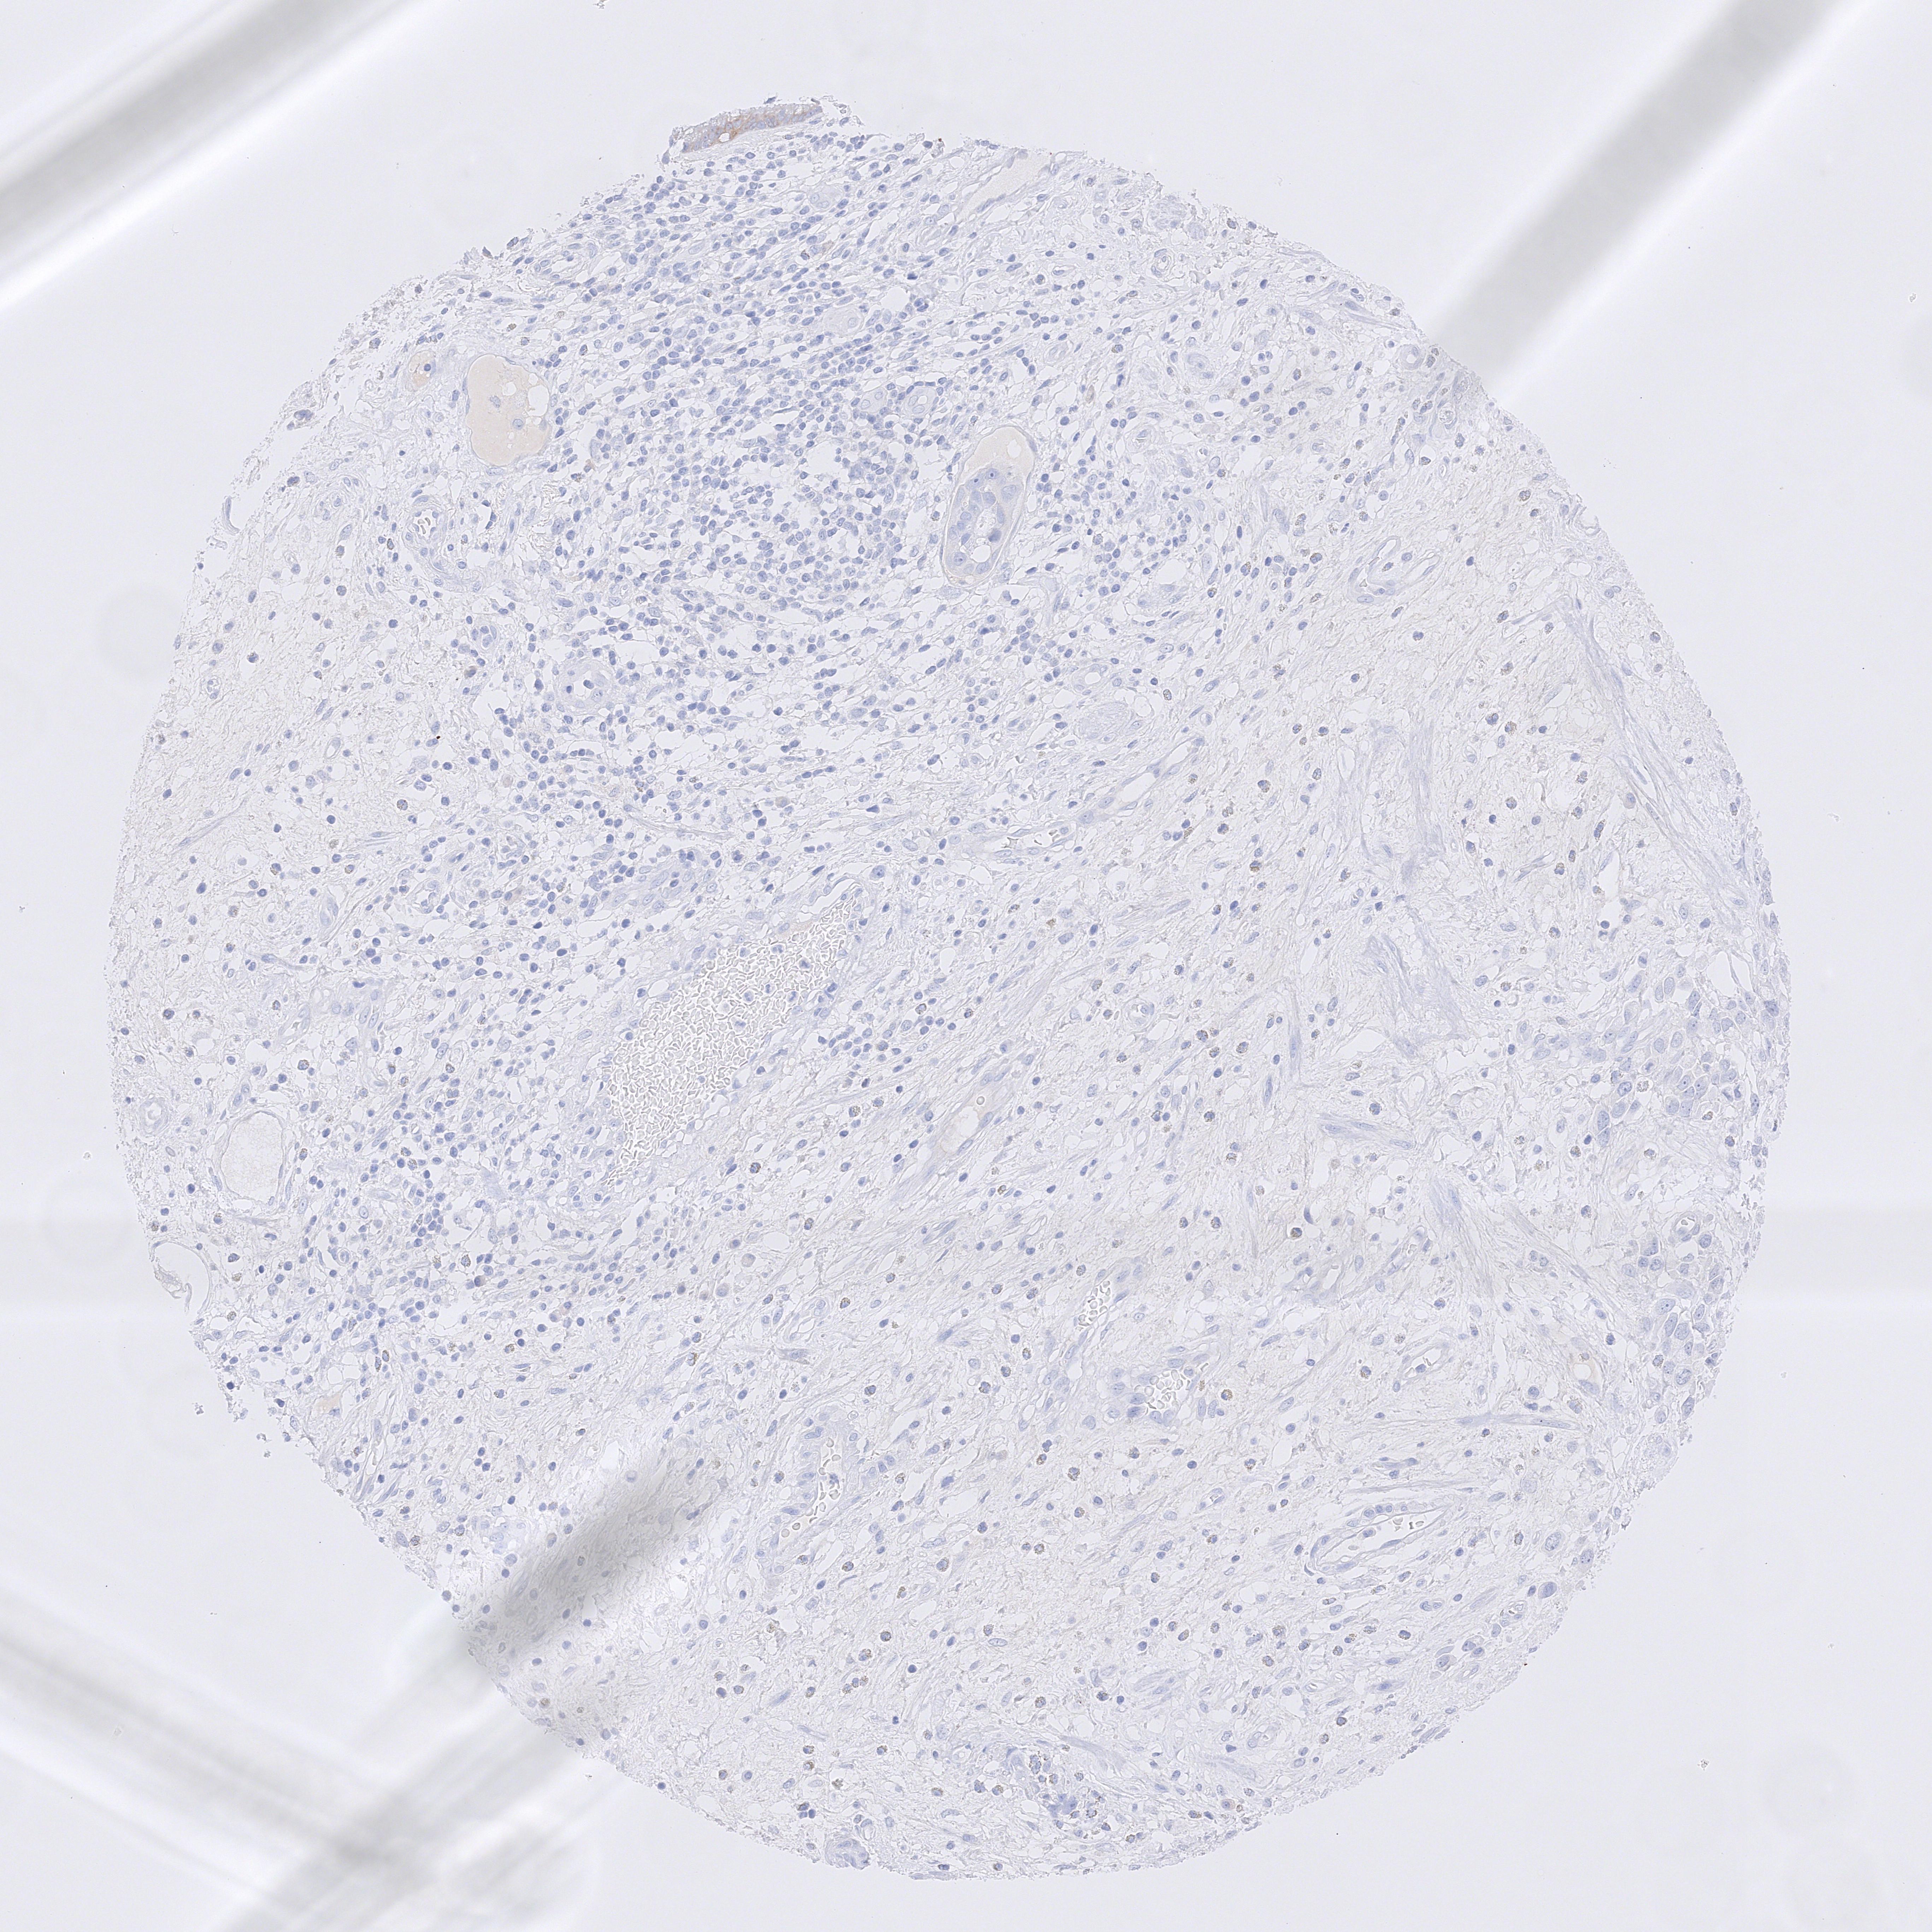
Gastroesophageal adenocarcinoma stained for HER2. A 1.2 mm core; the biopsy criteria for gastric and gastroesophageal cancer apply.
HER2 status: negative